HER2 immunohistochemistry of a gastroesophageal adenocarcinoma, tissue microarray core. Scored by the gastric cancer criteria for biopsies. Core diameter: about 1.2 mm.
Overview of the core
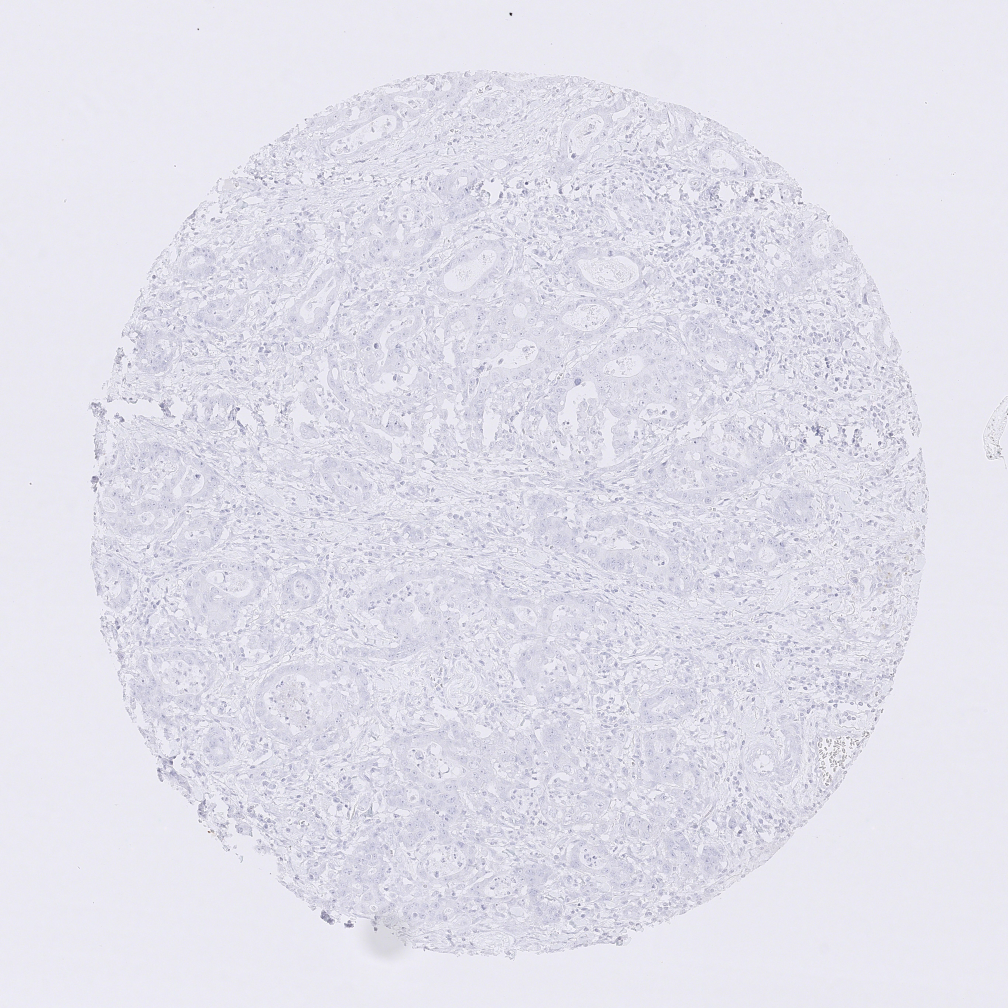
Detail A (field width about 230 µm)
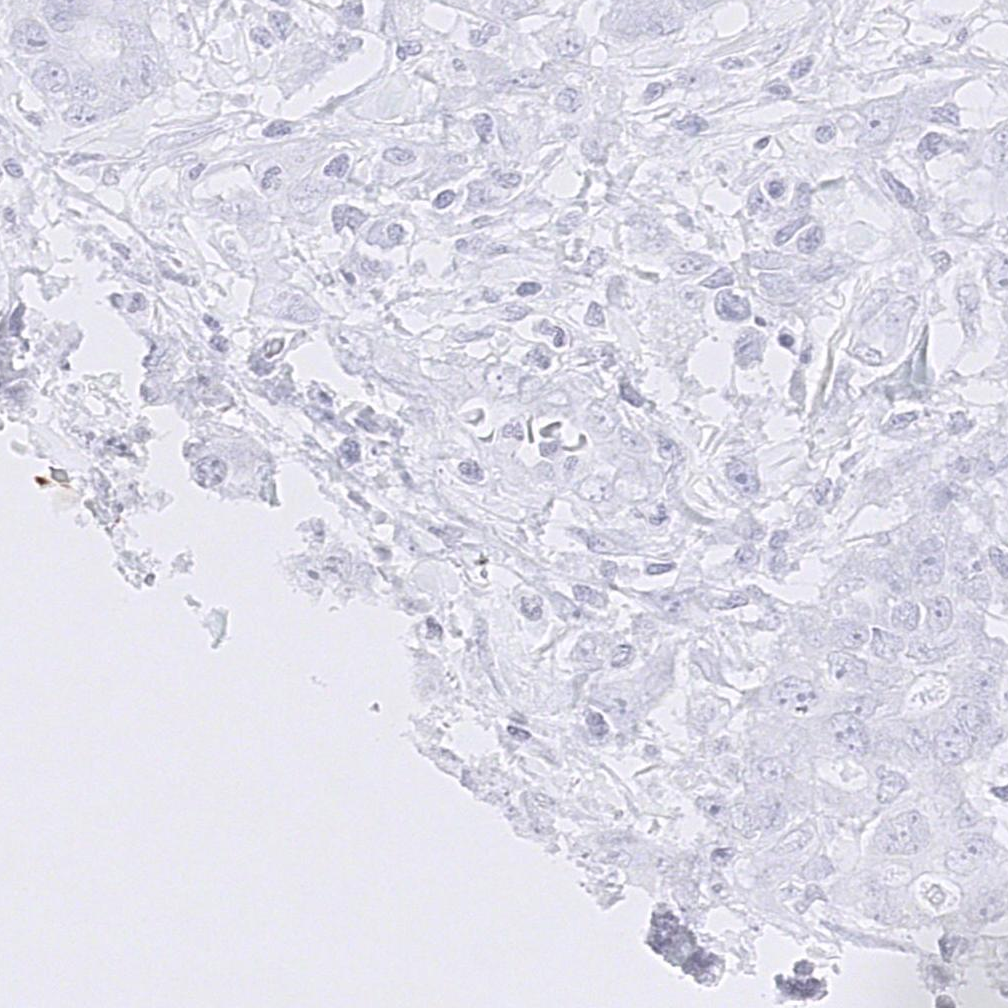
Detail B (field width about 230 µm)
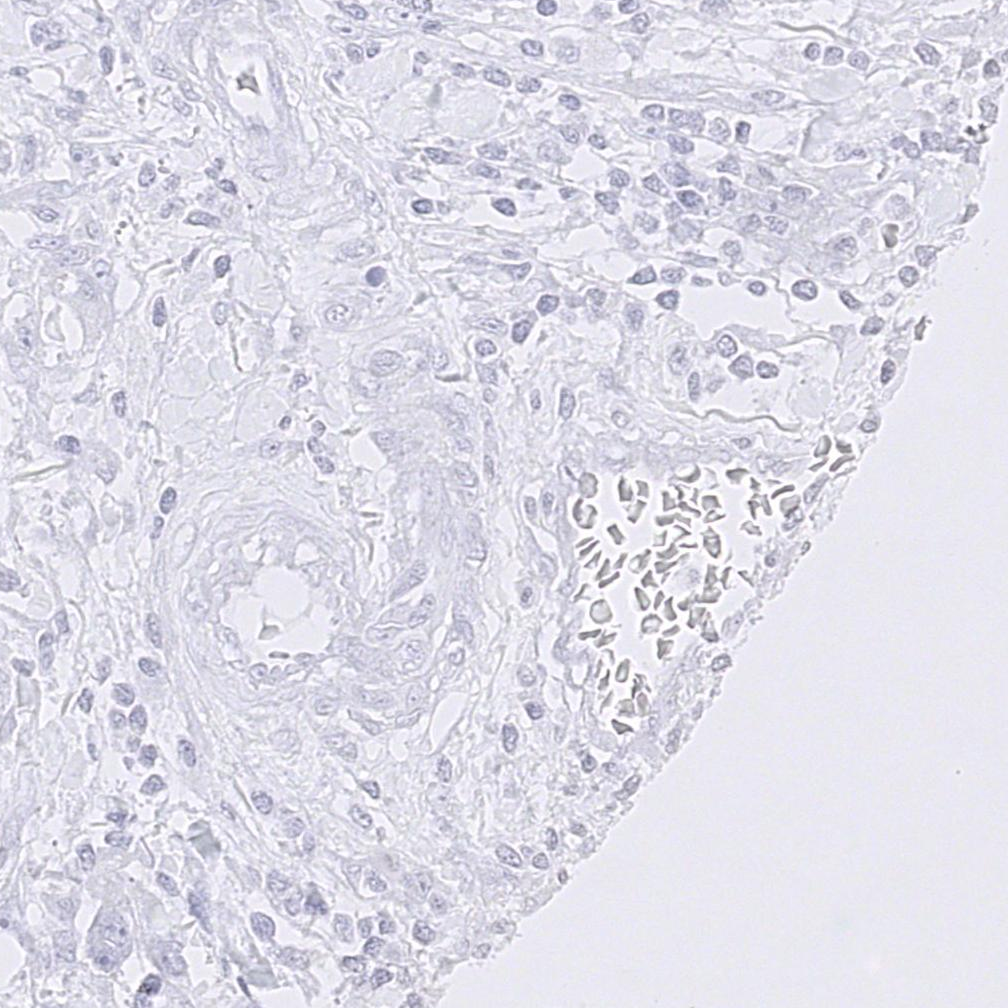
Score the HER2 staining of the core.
HER2 IHC score: 0, negative. This score means no membrane staining, or staining in fewer than 5 tumor cells.